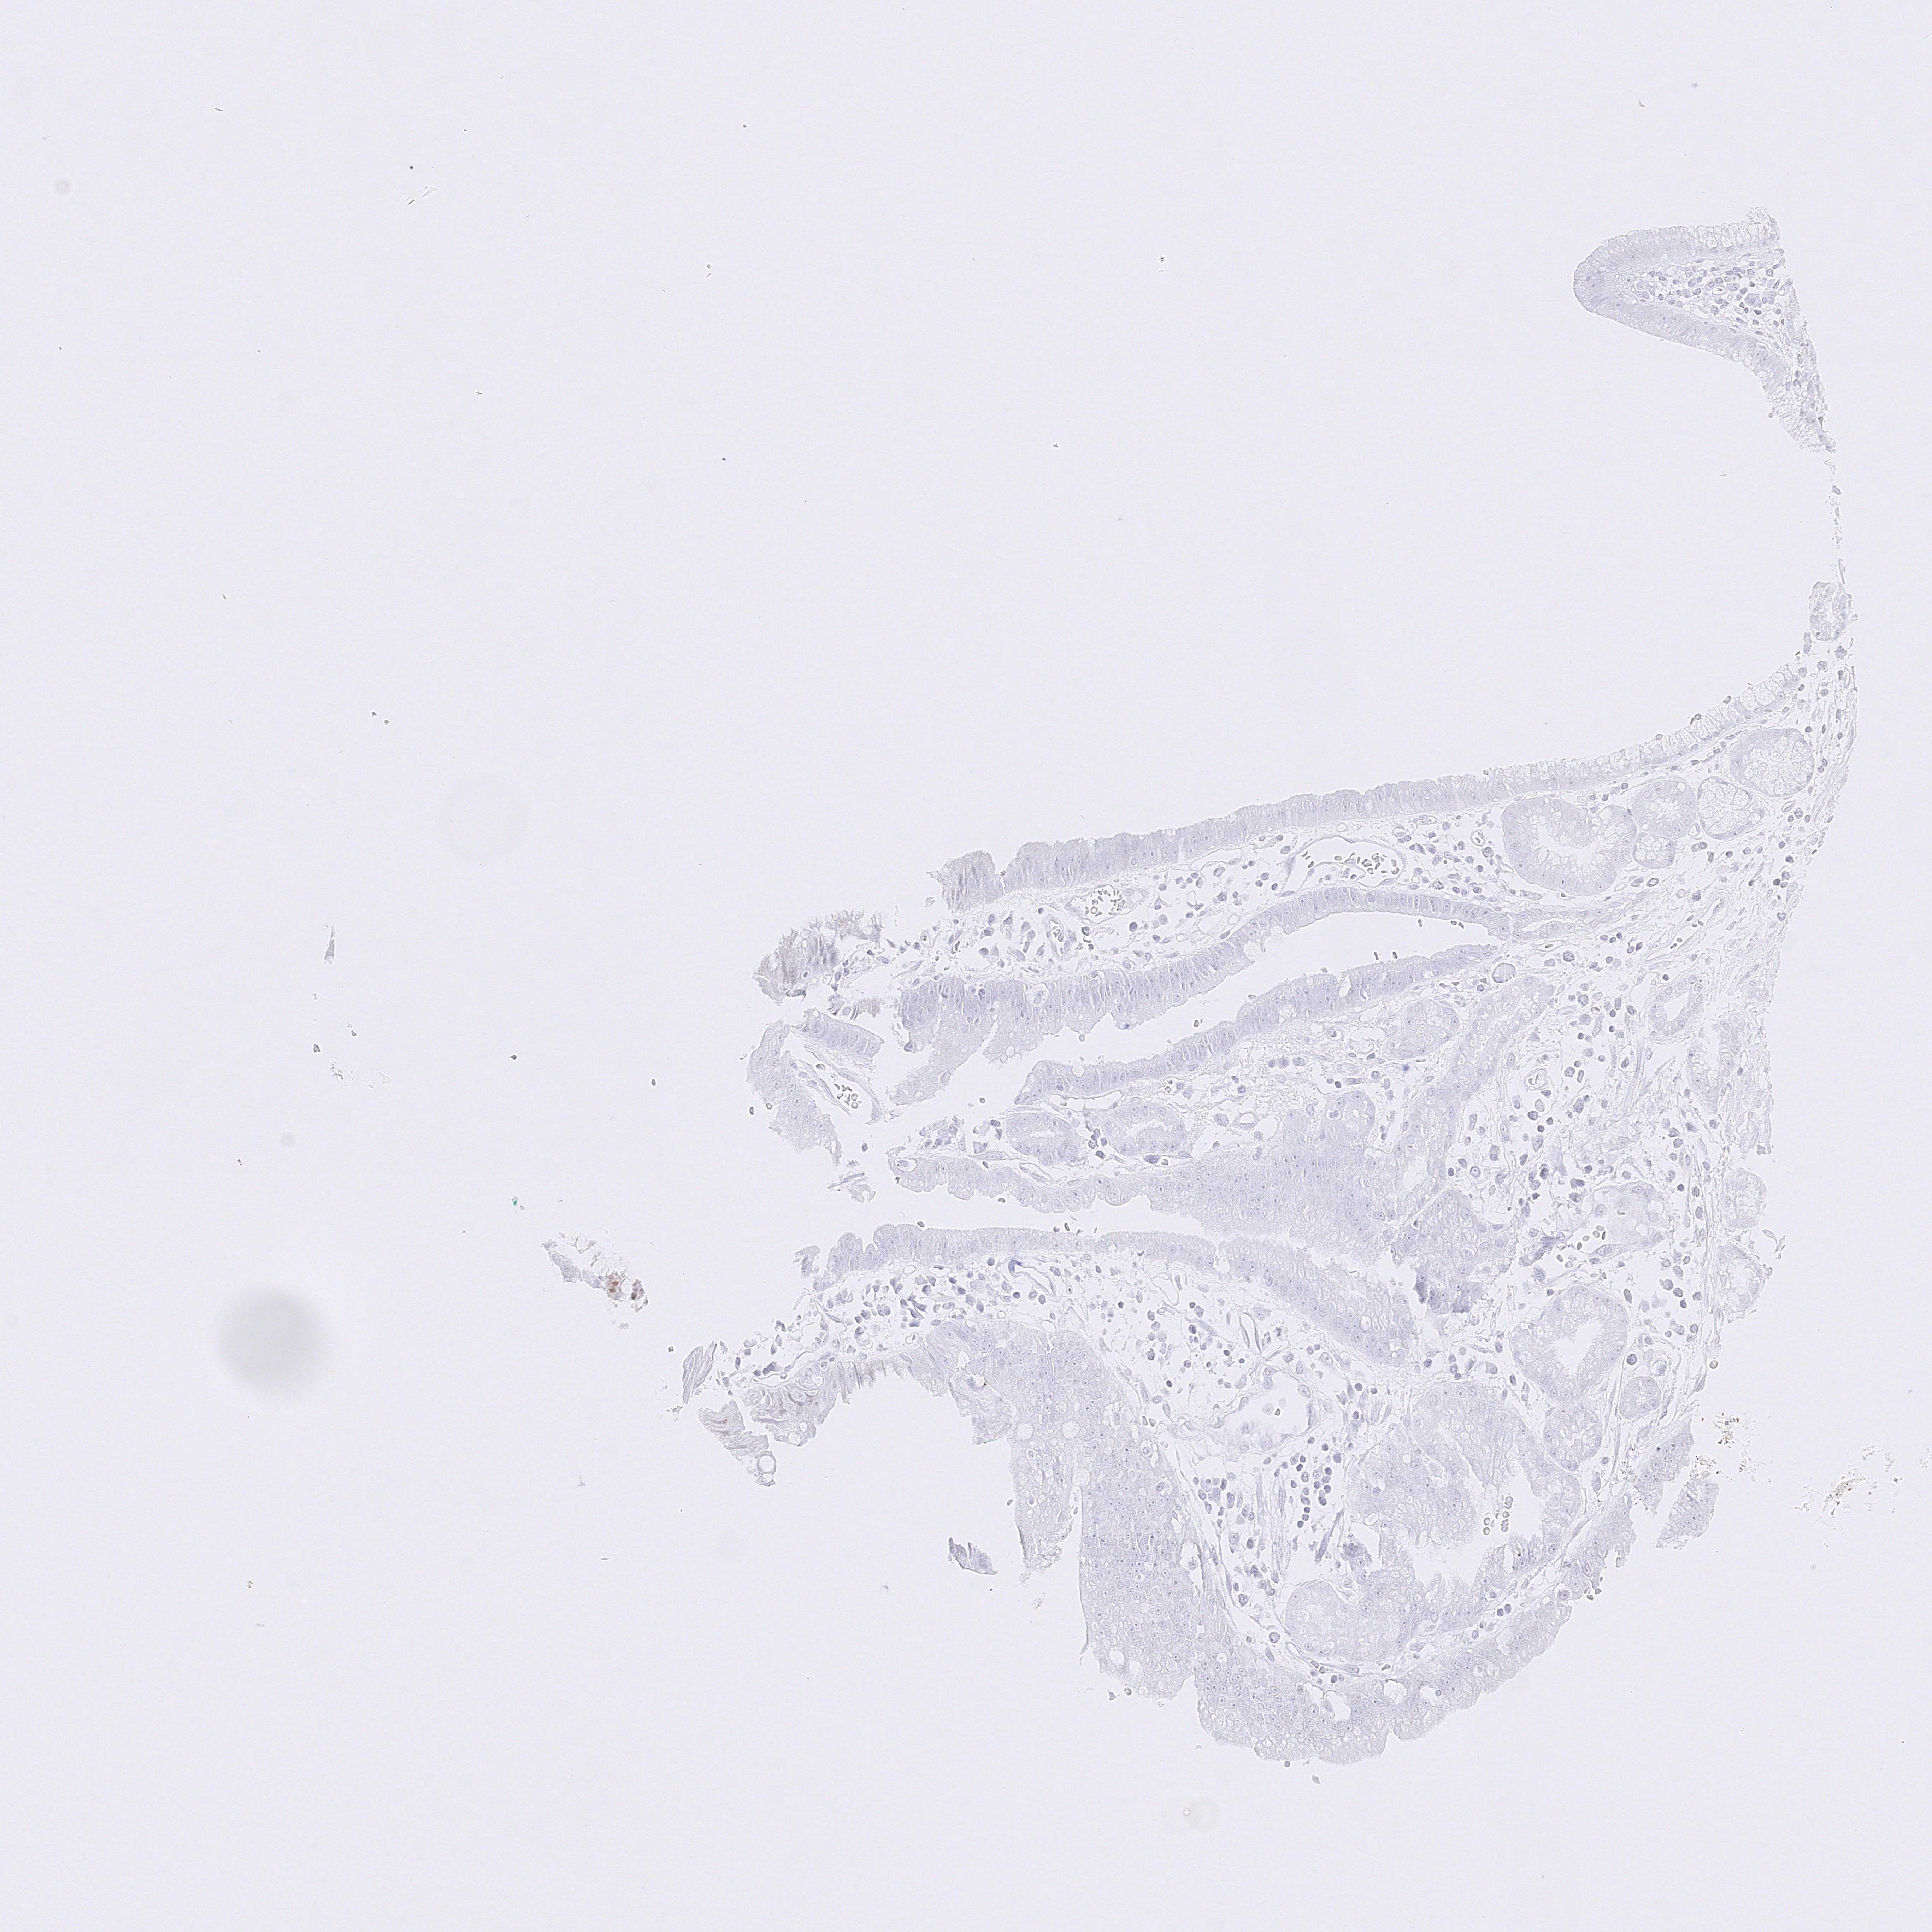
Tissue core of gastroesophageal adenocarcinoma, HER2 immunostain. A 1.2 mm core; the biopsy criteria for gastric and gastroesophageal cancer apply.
IHC score: 0, negative. This score means no group of 5 or more tumor cells with membrane staining.